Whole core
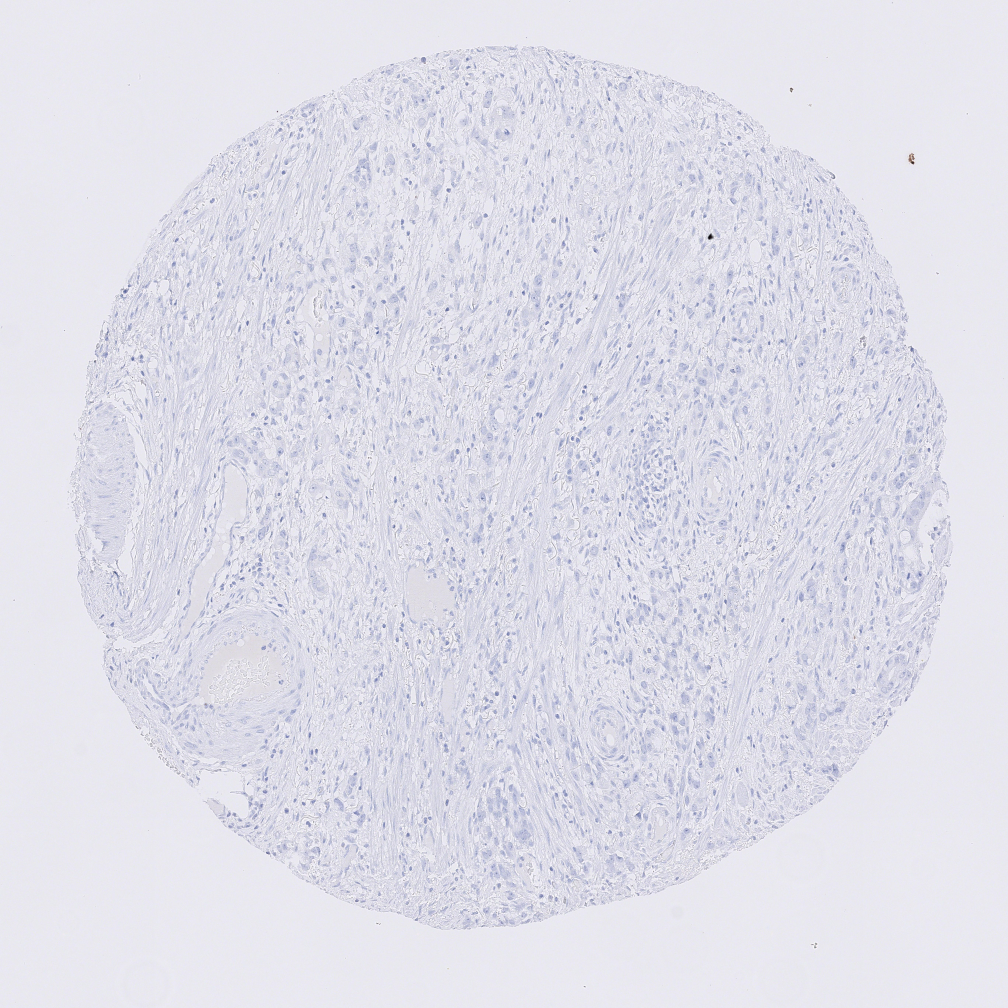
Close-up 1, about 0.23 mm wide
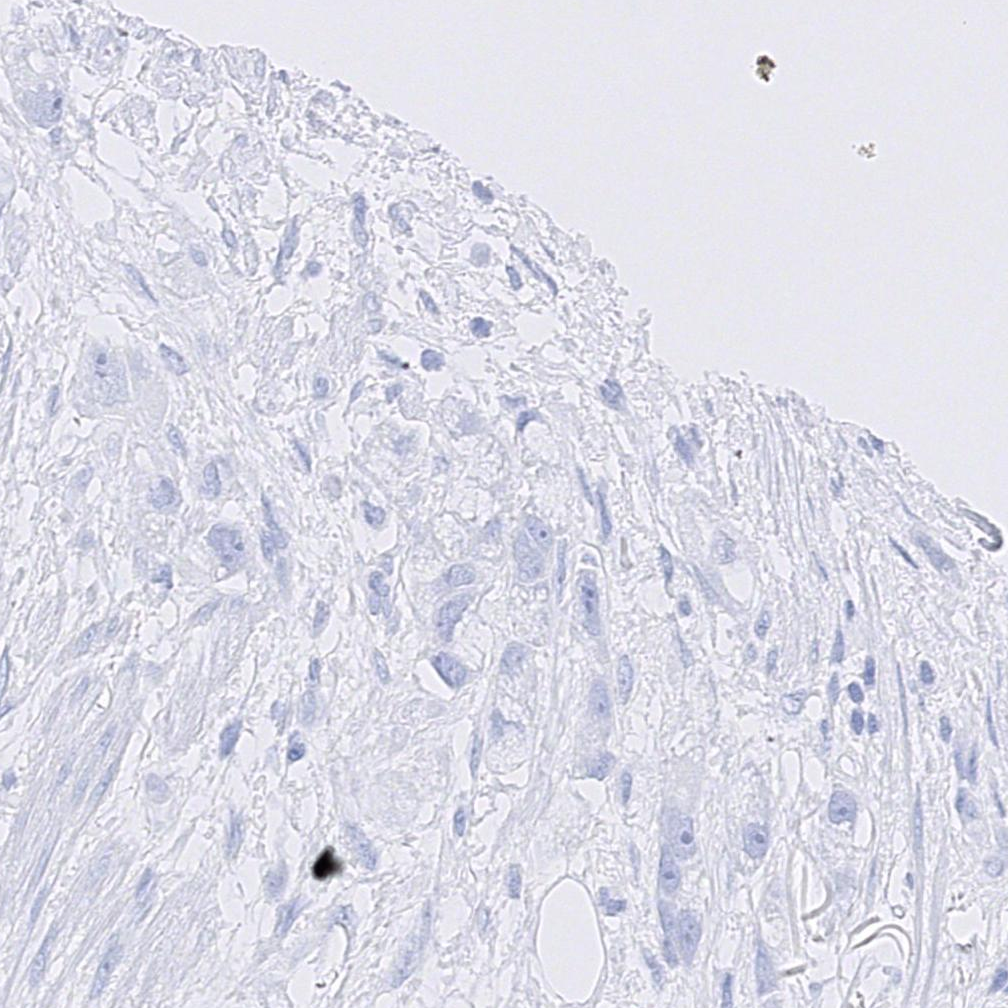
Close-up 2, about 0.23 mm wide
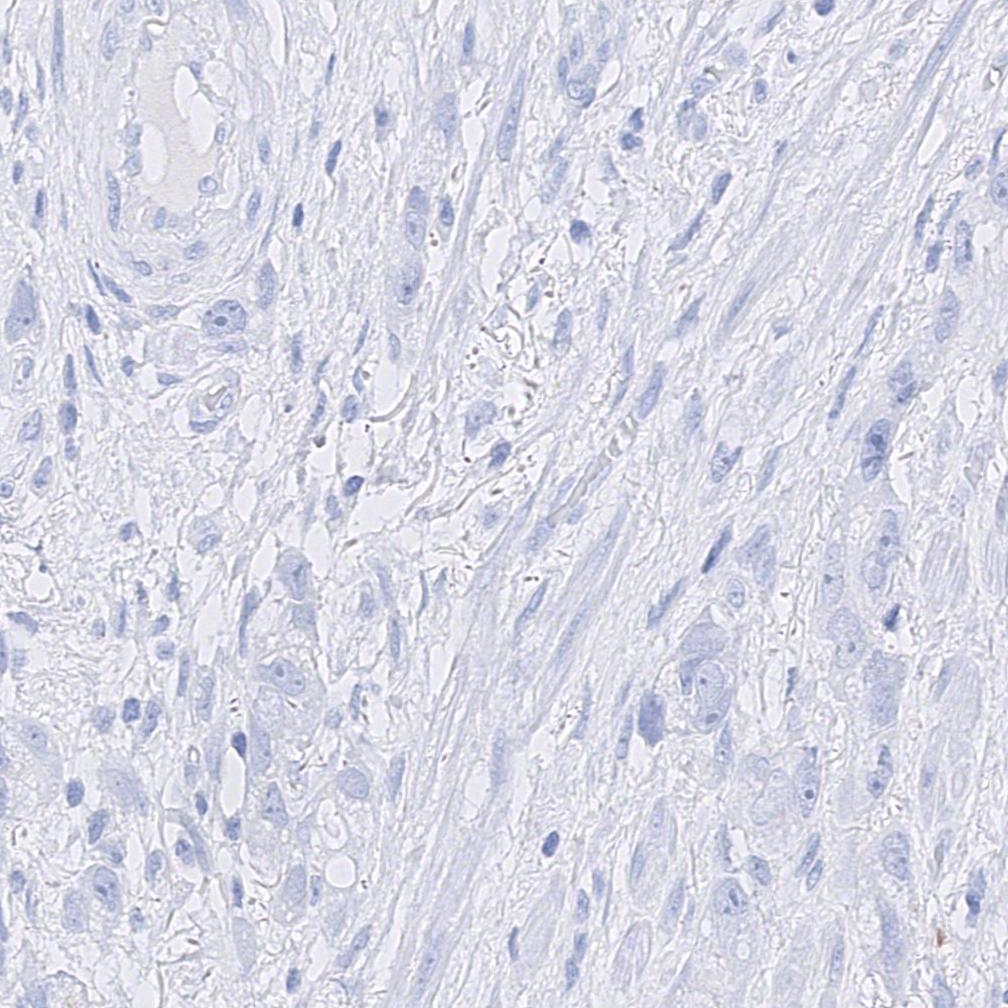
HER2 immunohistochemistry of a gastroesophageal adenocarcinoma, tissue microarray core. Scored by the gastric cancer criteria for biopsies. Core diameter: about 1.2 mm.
{"her2_ihc_score": "0", "interpretation": "negative"}